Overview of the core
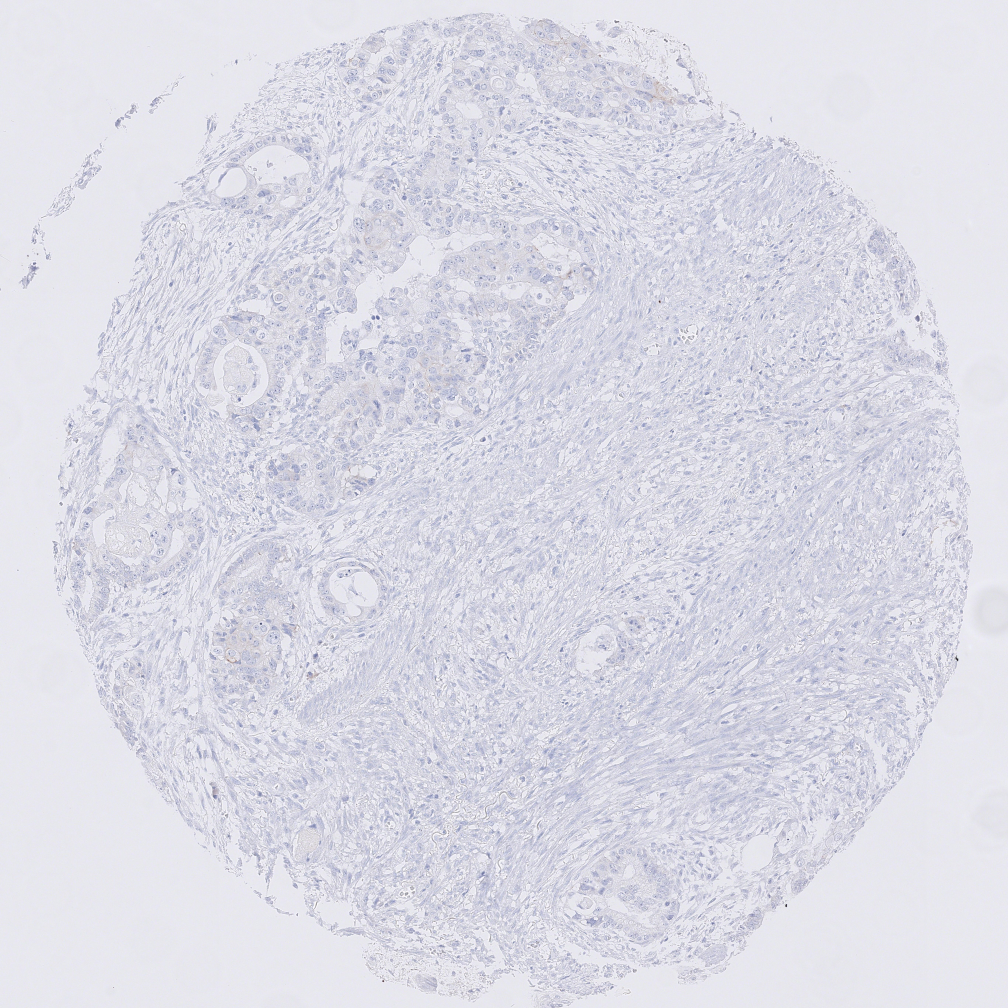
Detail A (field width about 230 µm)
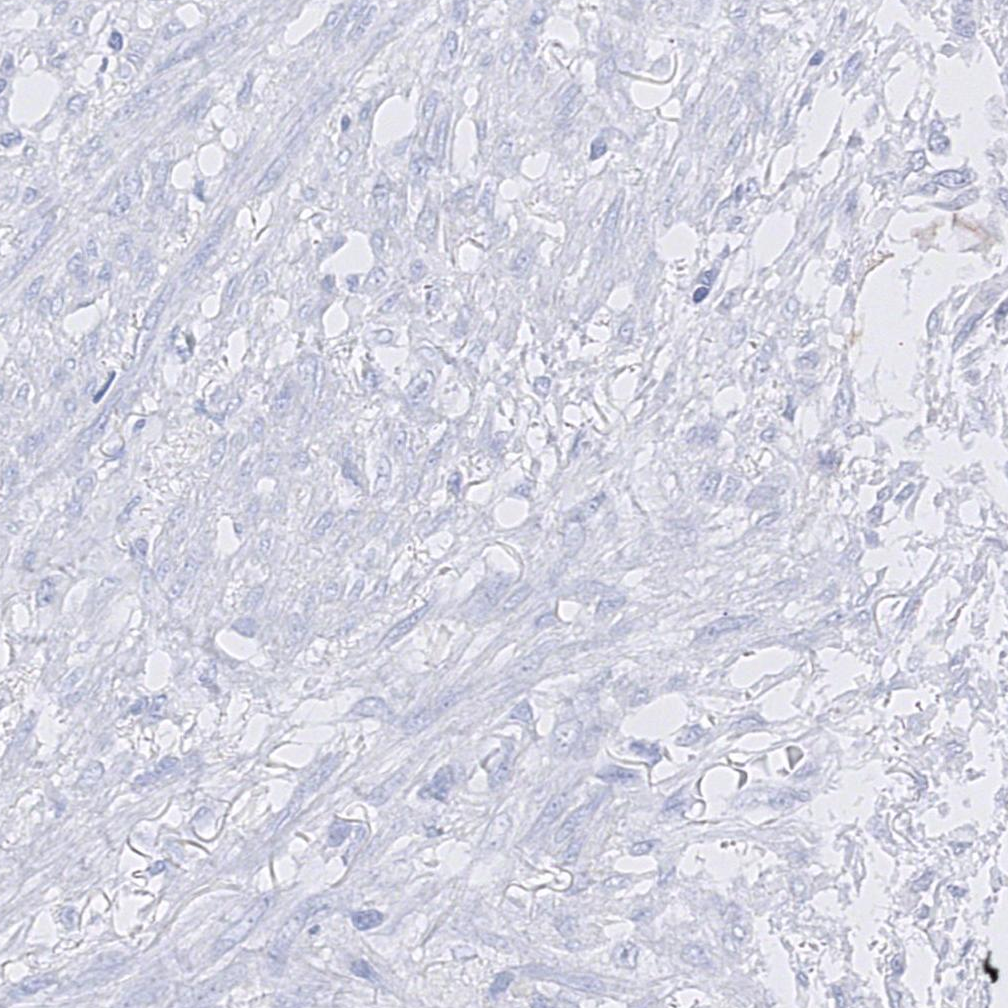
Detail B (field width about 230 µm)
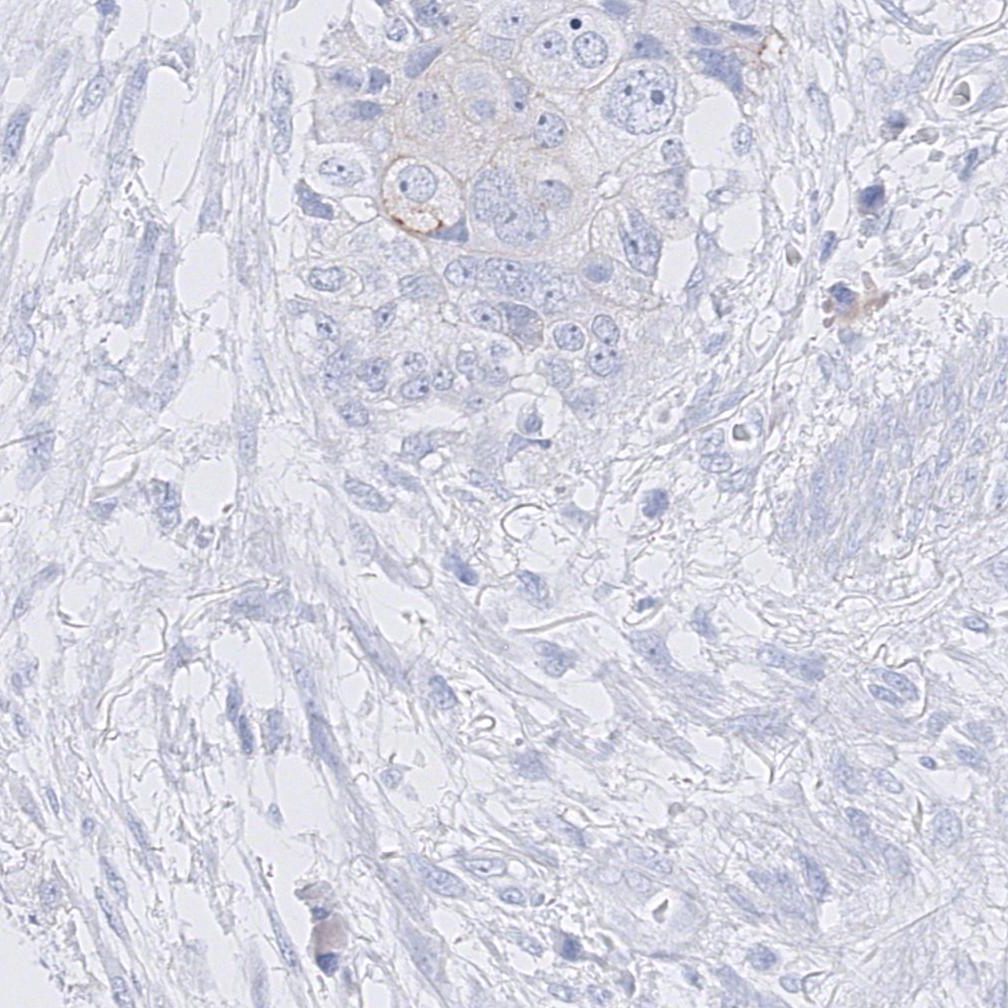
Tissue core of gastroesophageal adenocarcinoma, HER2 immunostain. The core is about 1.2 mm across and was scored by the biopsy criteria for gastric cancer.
{"her2_status": "negative"}